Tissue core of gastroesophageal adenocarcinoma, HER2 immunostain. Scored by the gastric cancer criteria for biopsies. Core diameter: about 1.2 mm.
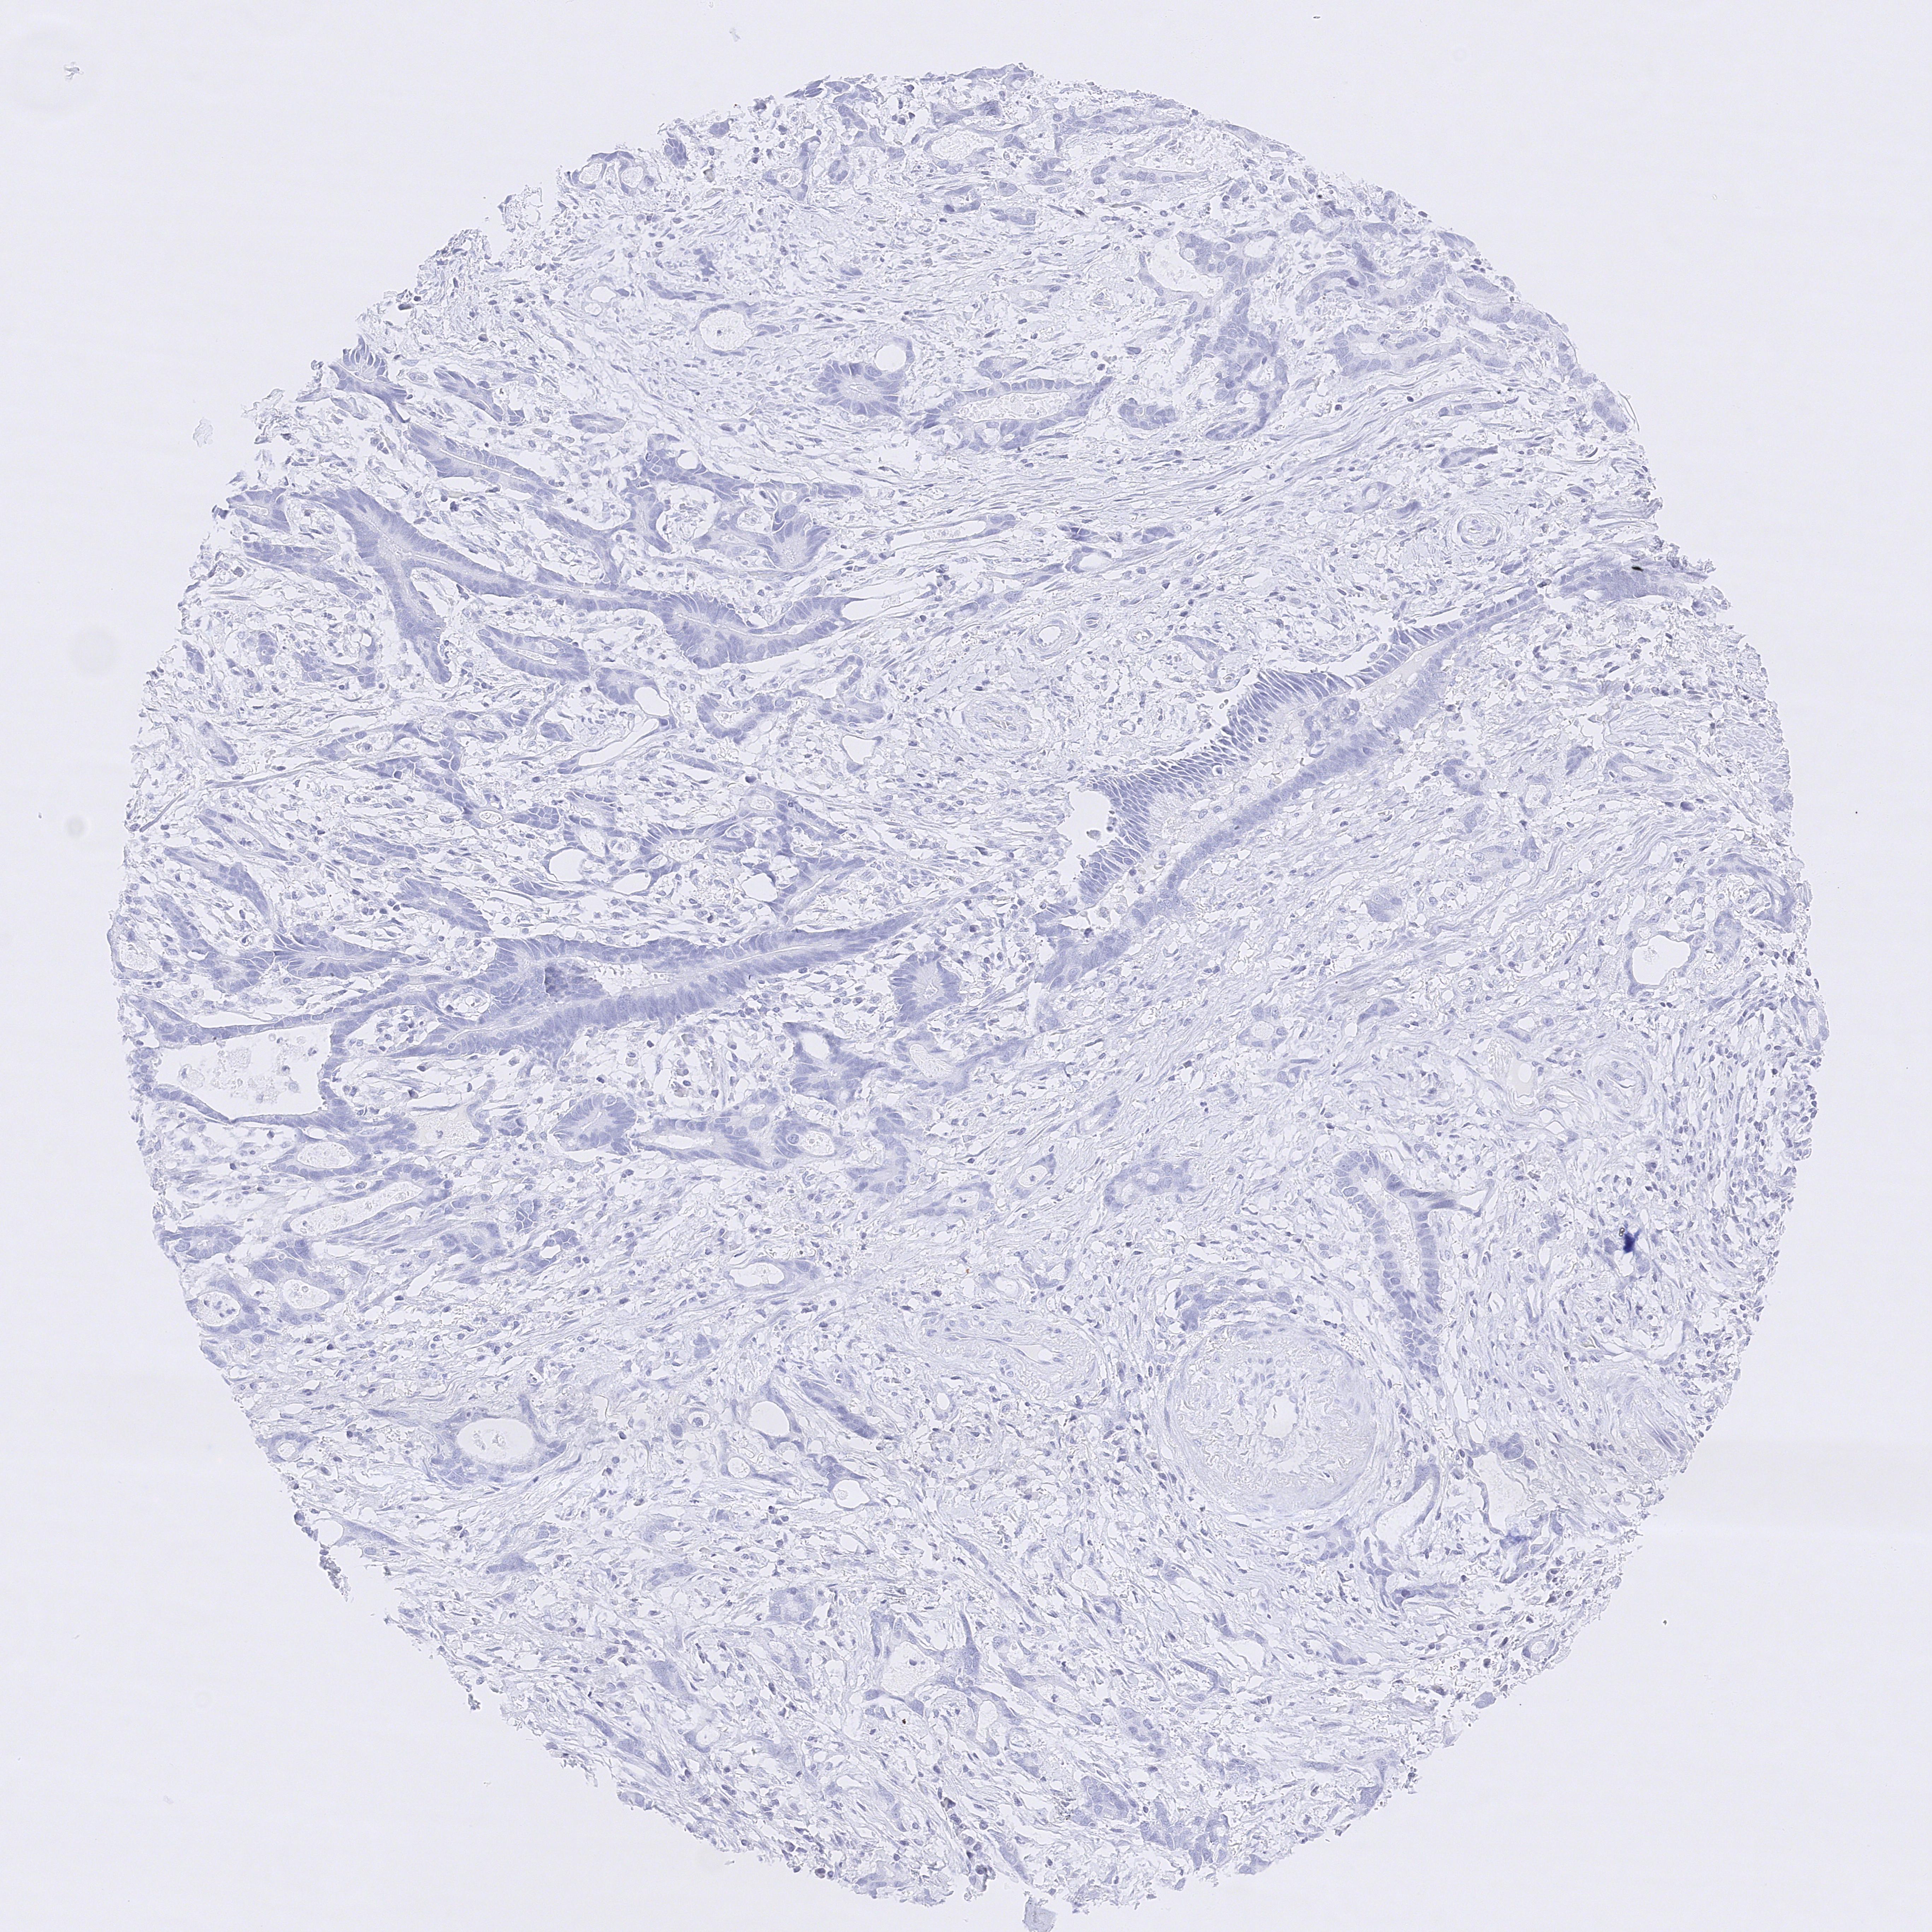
{"her2_ihc_score": "0", "interpretation": "negative"}